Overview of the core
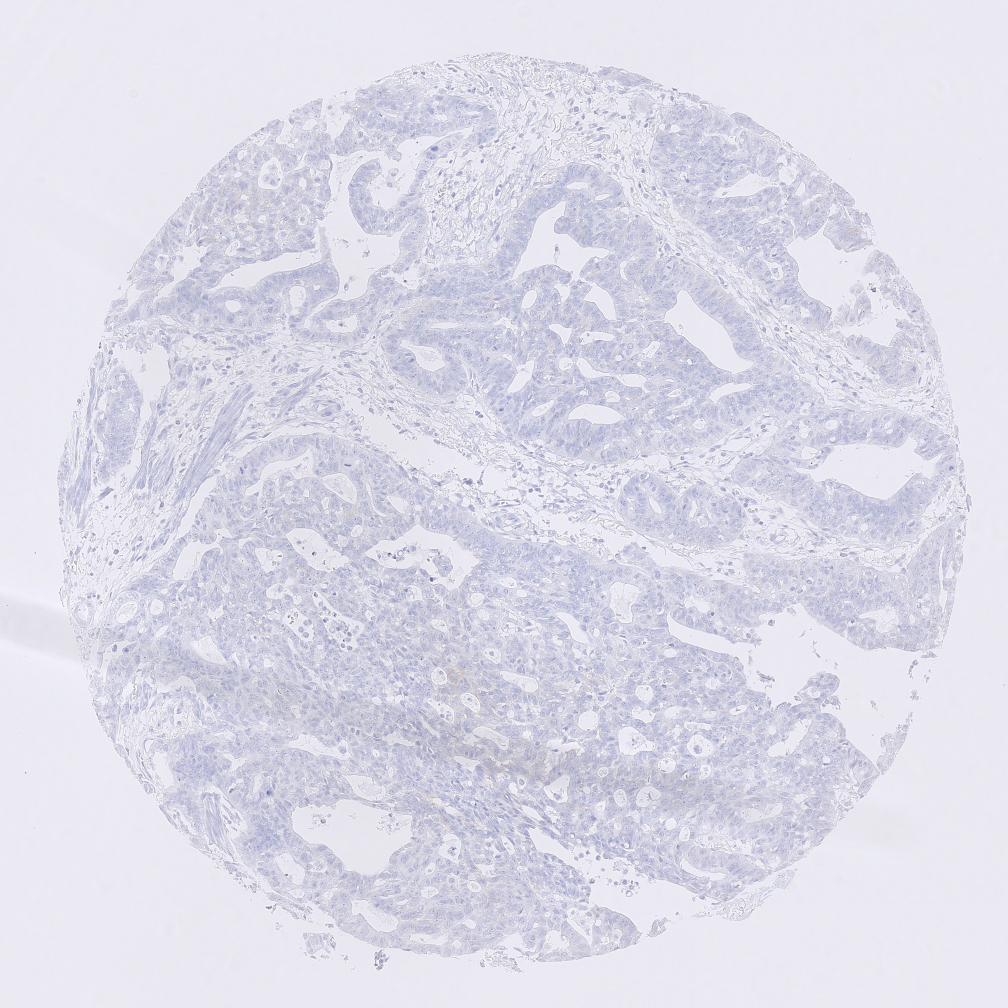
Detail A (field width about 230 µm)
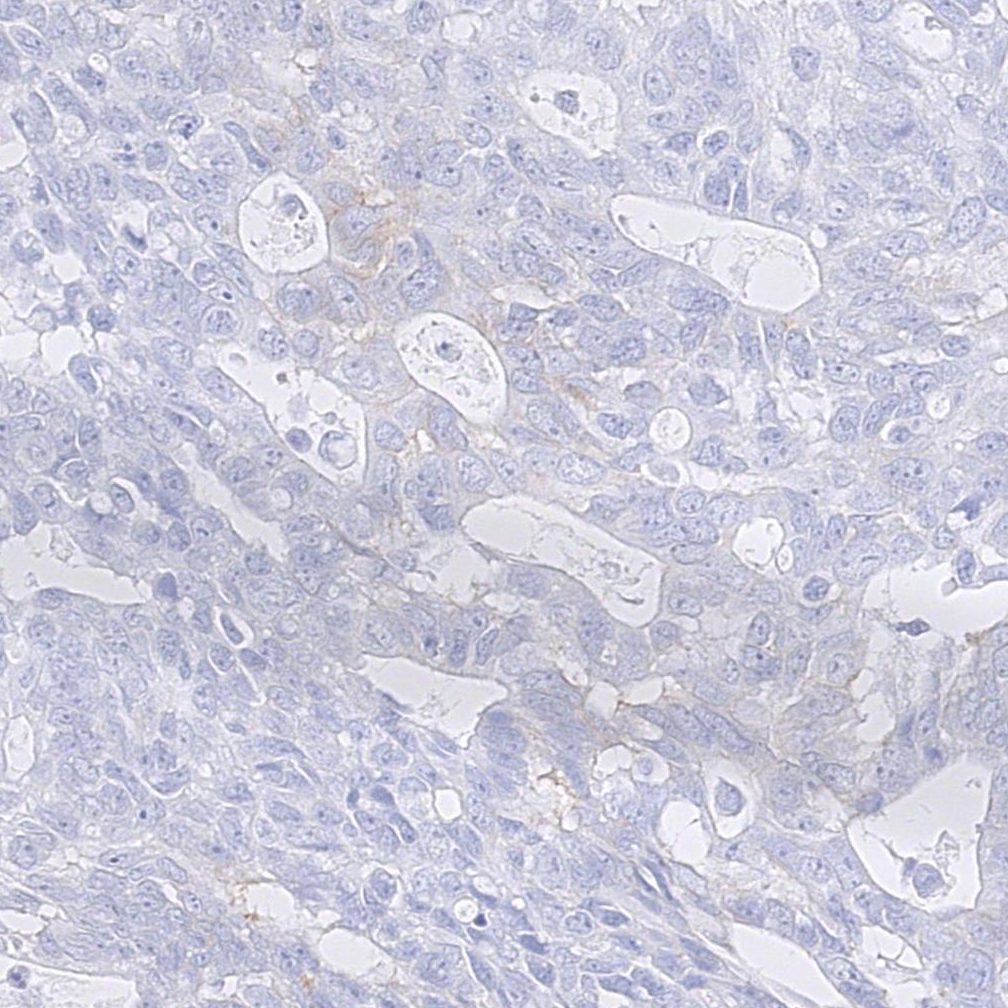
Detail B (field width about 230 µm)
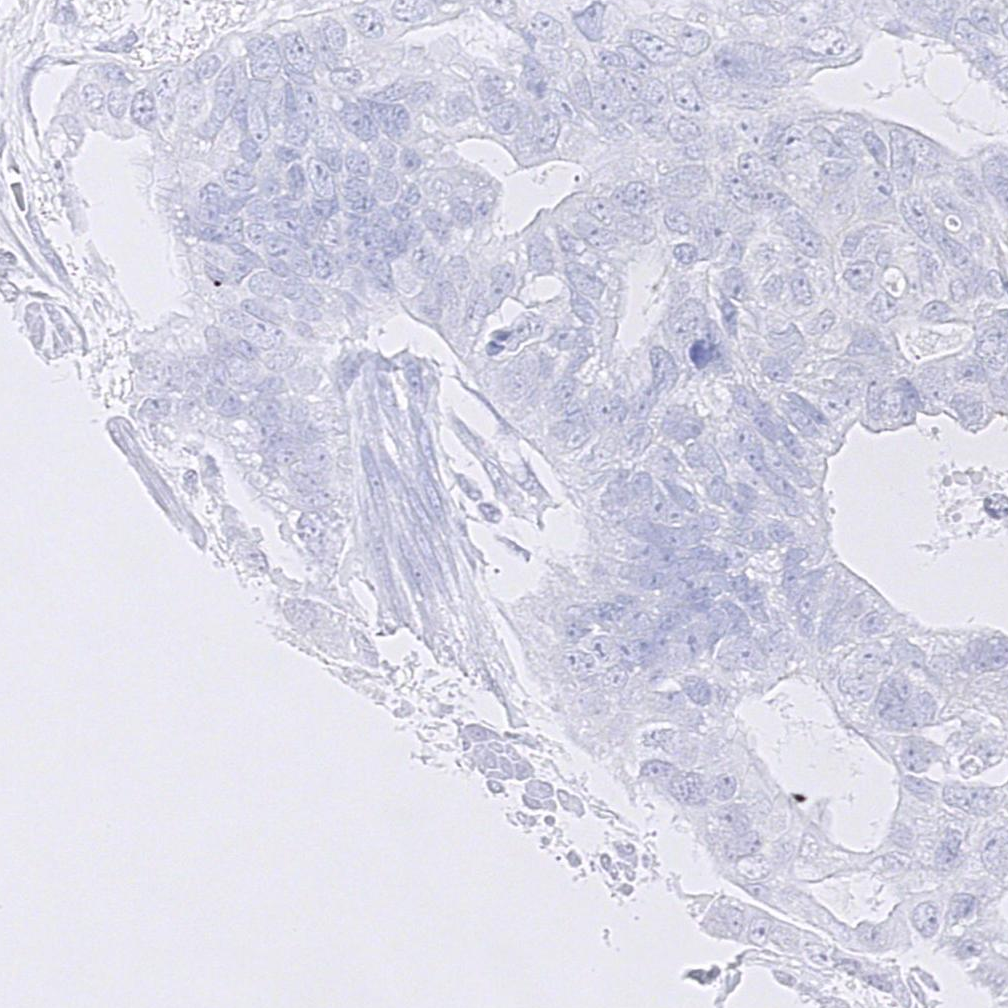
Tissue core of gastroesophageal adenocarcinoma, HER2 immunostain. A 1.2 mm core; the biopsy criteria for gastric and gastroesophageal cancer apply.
HER2 score: 0 (negative).